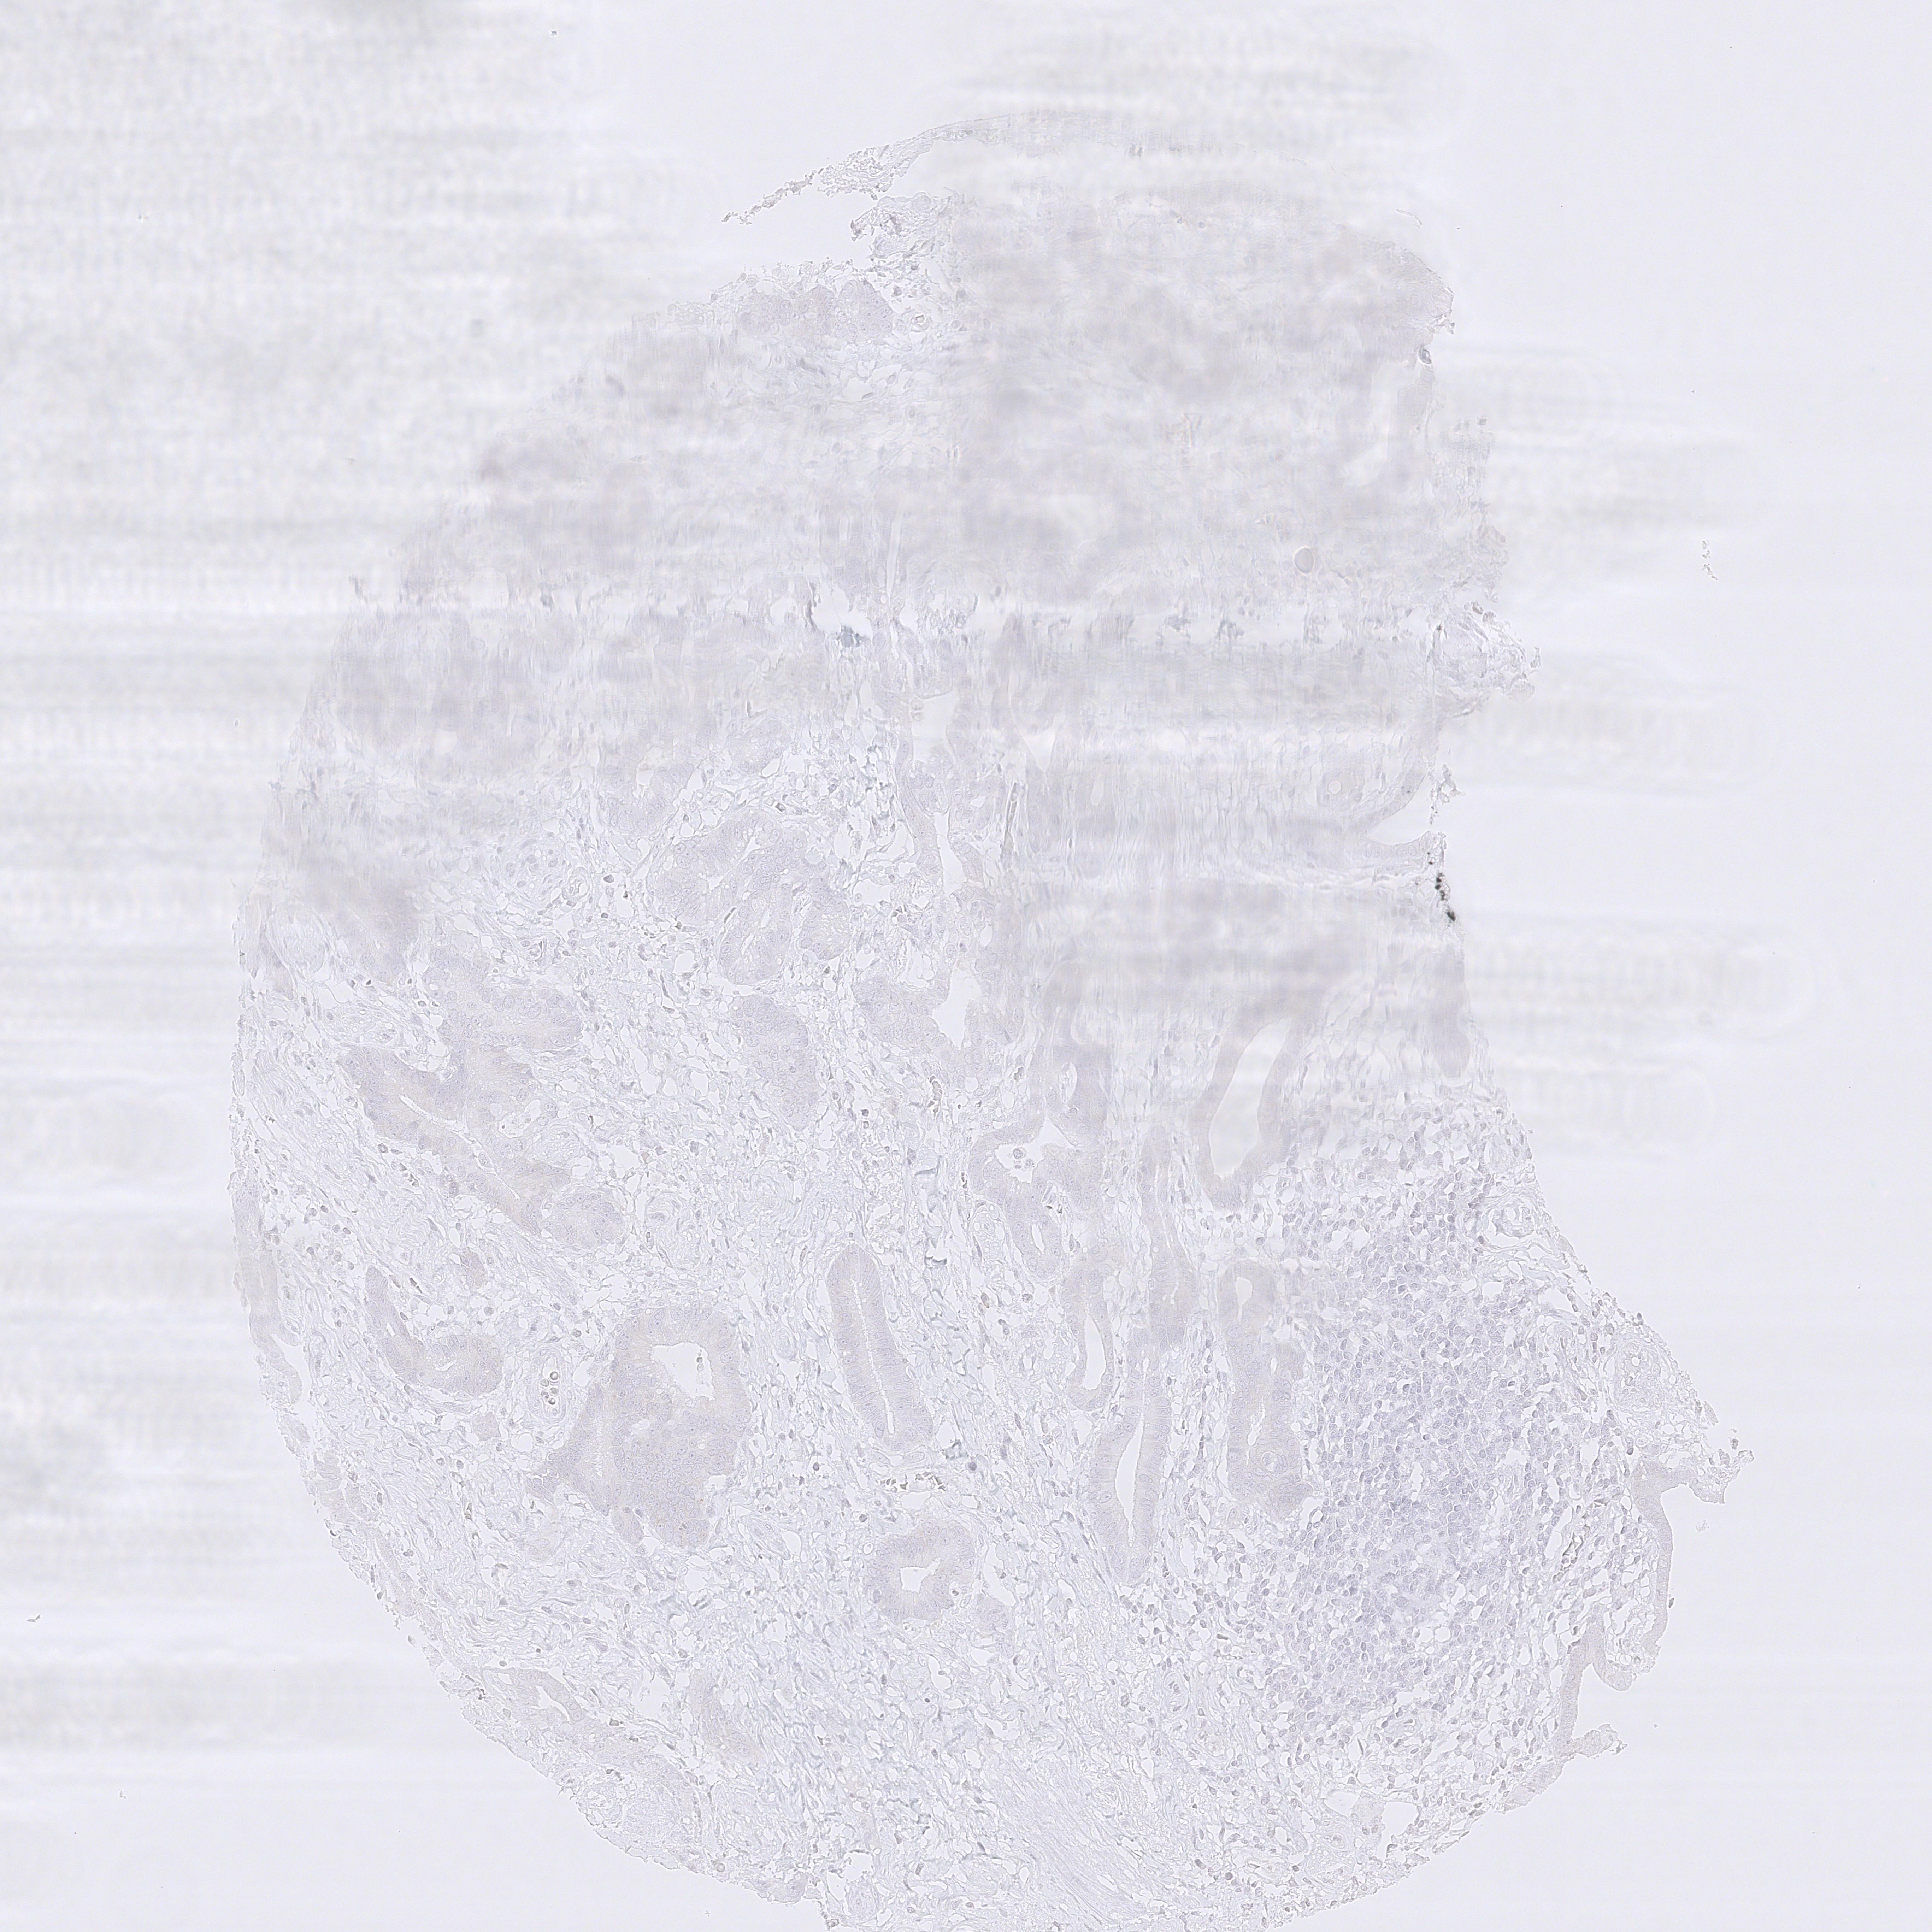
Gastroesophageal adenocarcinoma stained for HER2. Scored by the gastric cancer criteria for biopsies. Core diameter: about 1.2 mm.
HER2 IHC score: 0
Interpretation: negative